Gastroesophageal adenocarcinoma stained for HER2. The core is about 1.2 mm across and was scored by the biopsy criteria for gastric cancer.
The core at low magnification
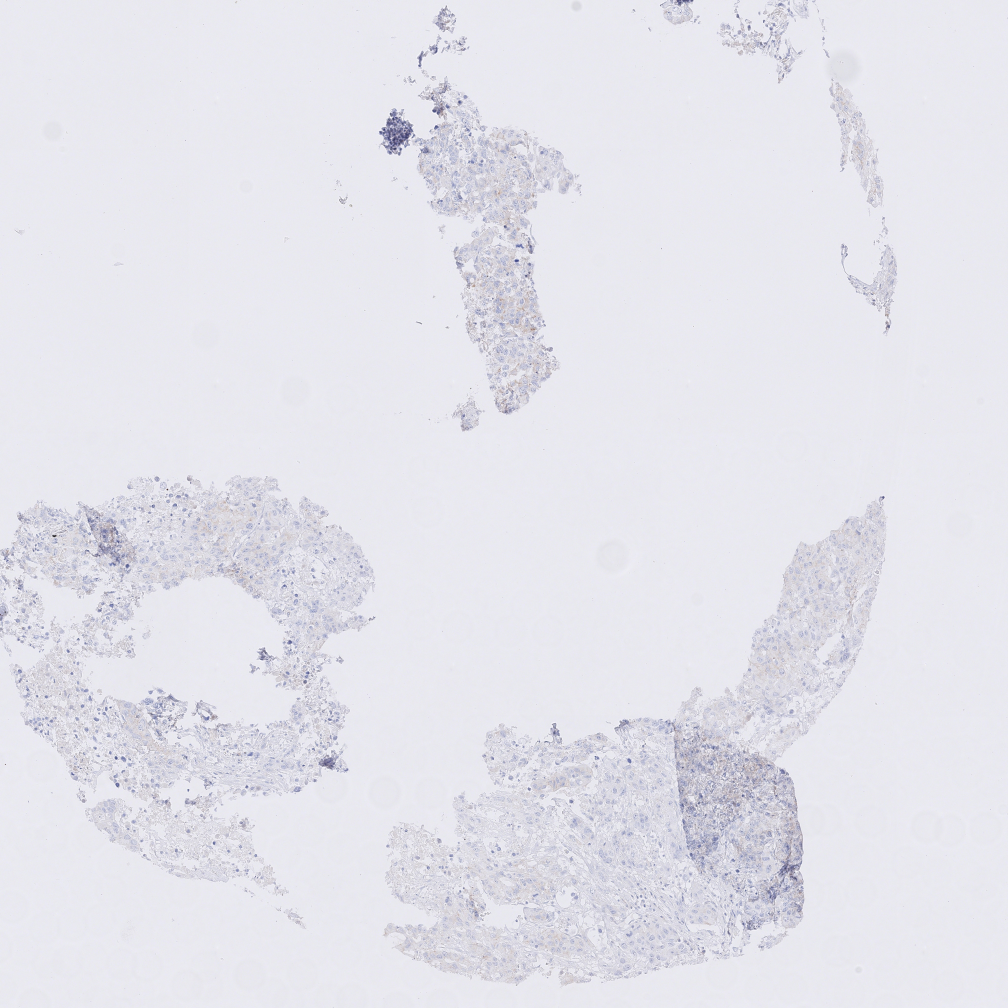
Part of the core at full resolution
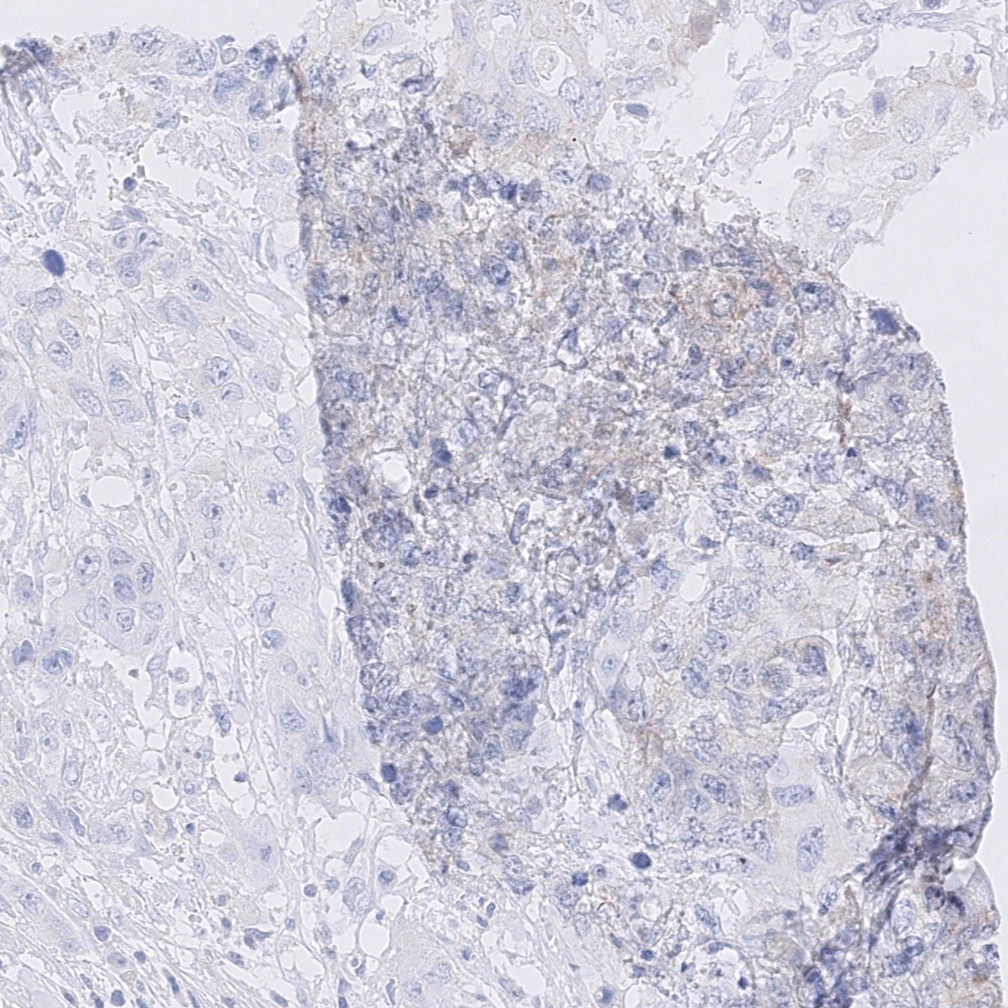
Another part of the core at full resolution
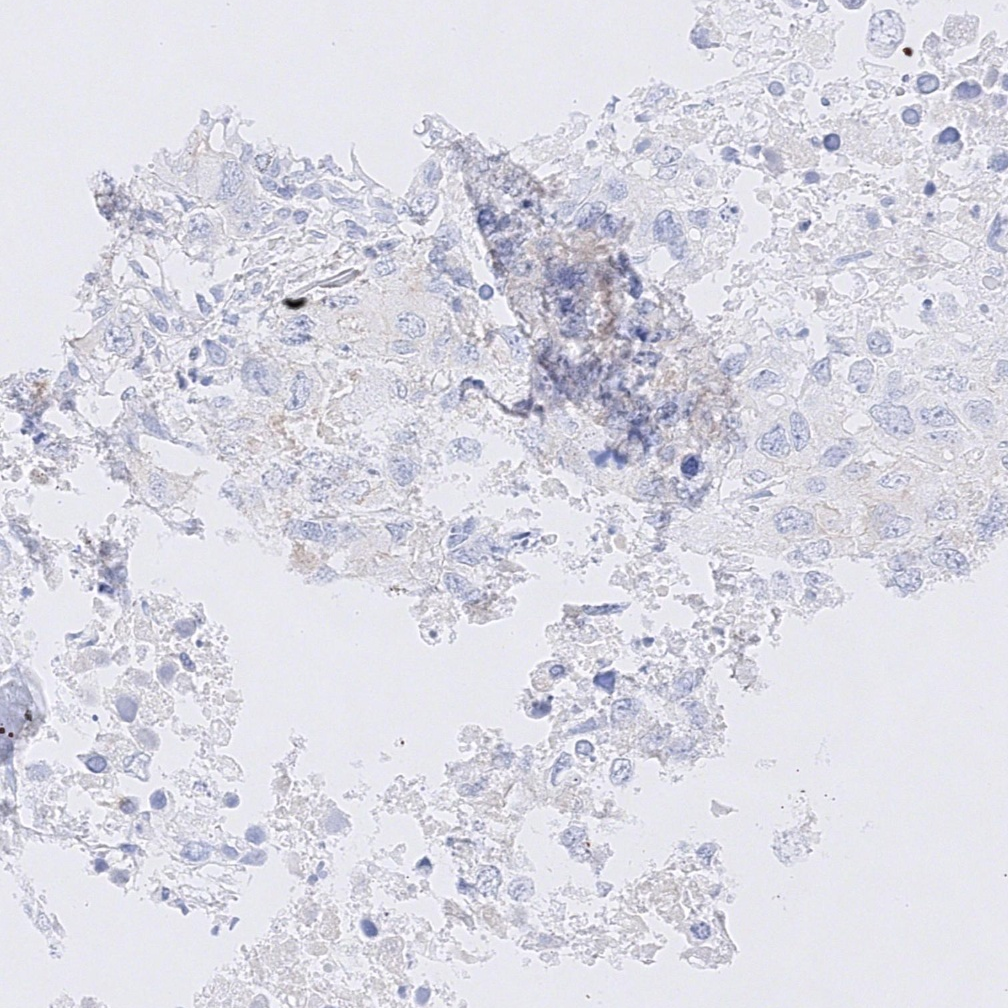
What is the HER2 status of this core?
The core is HER2-negative.